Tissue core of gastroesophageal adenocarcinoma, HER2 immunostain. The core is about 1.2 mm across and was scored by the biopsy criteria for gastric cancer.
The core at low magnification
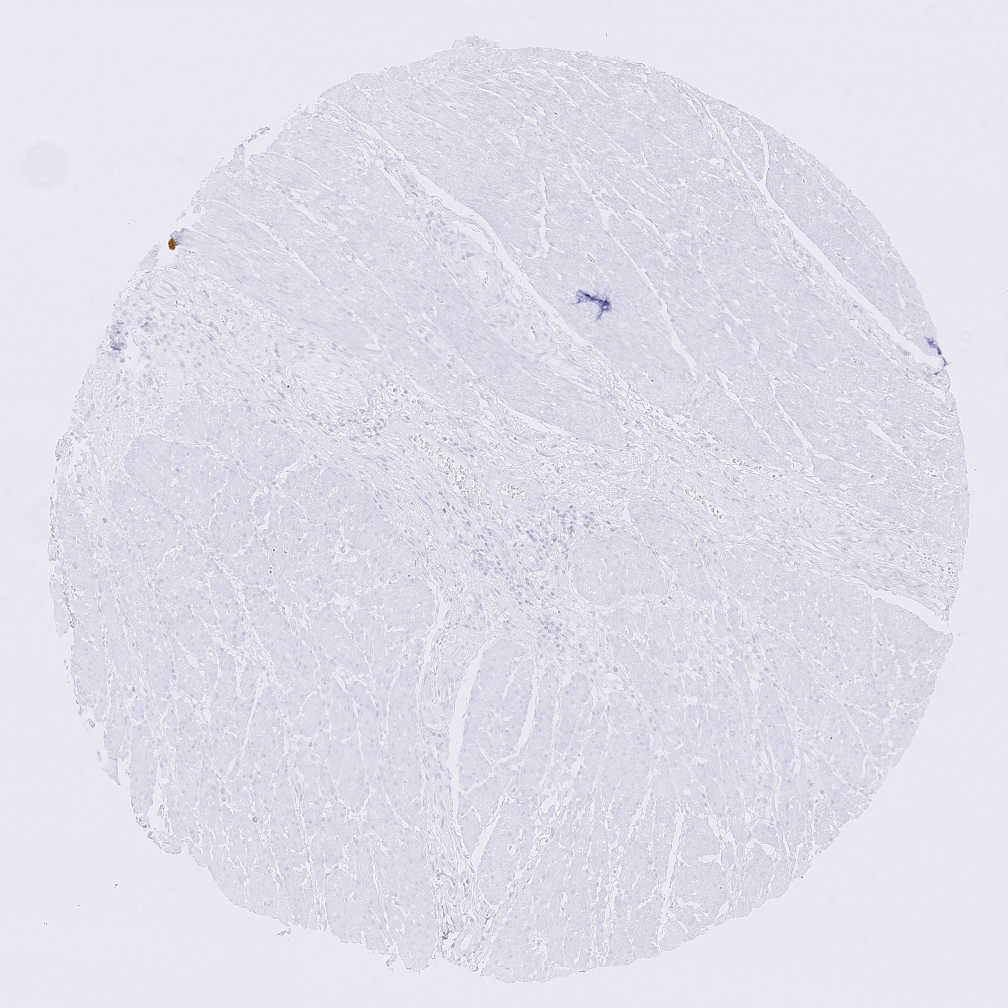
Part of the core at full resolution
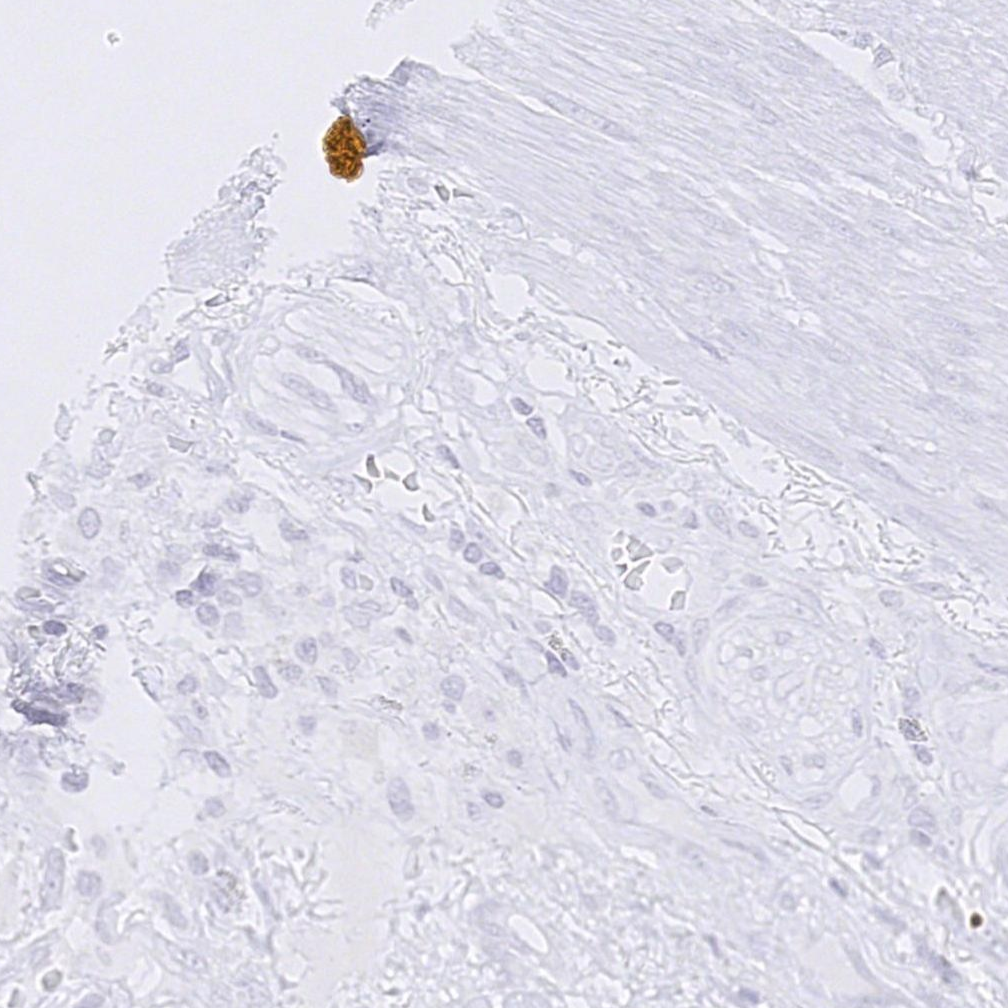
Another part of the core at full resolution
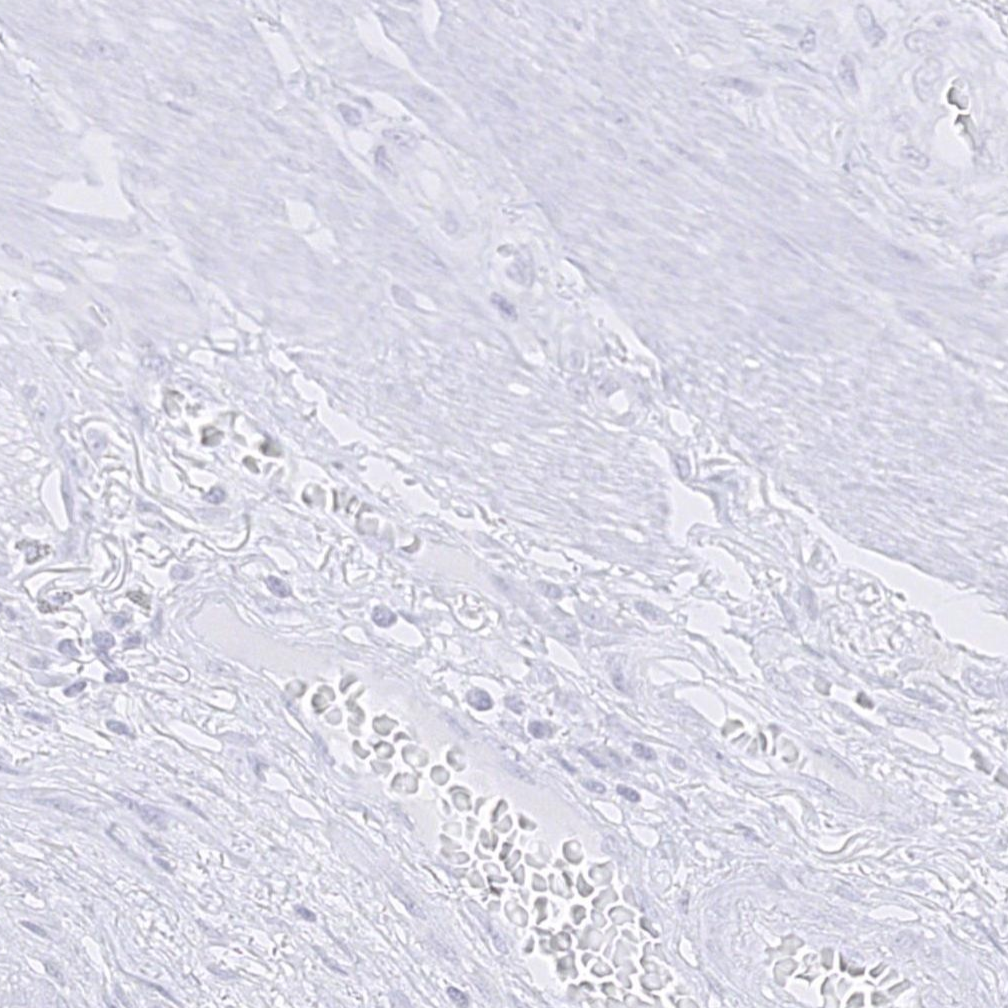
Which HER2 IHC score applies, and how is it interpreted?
HER2 score 0, negative.